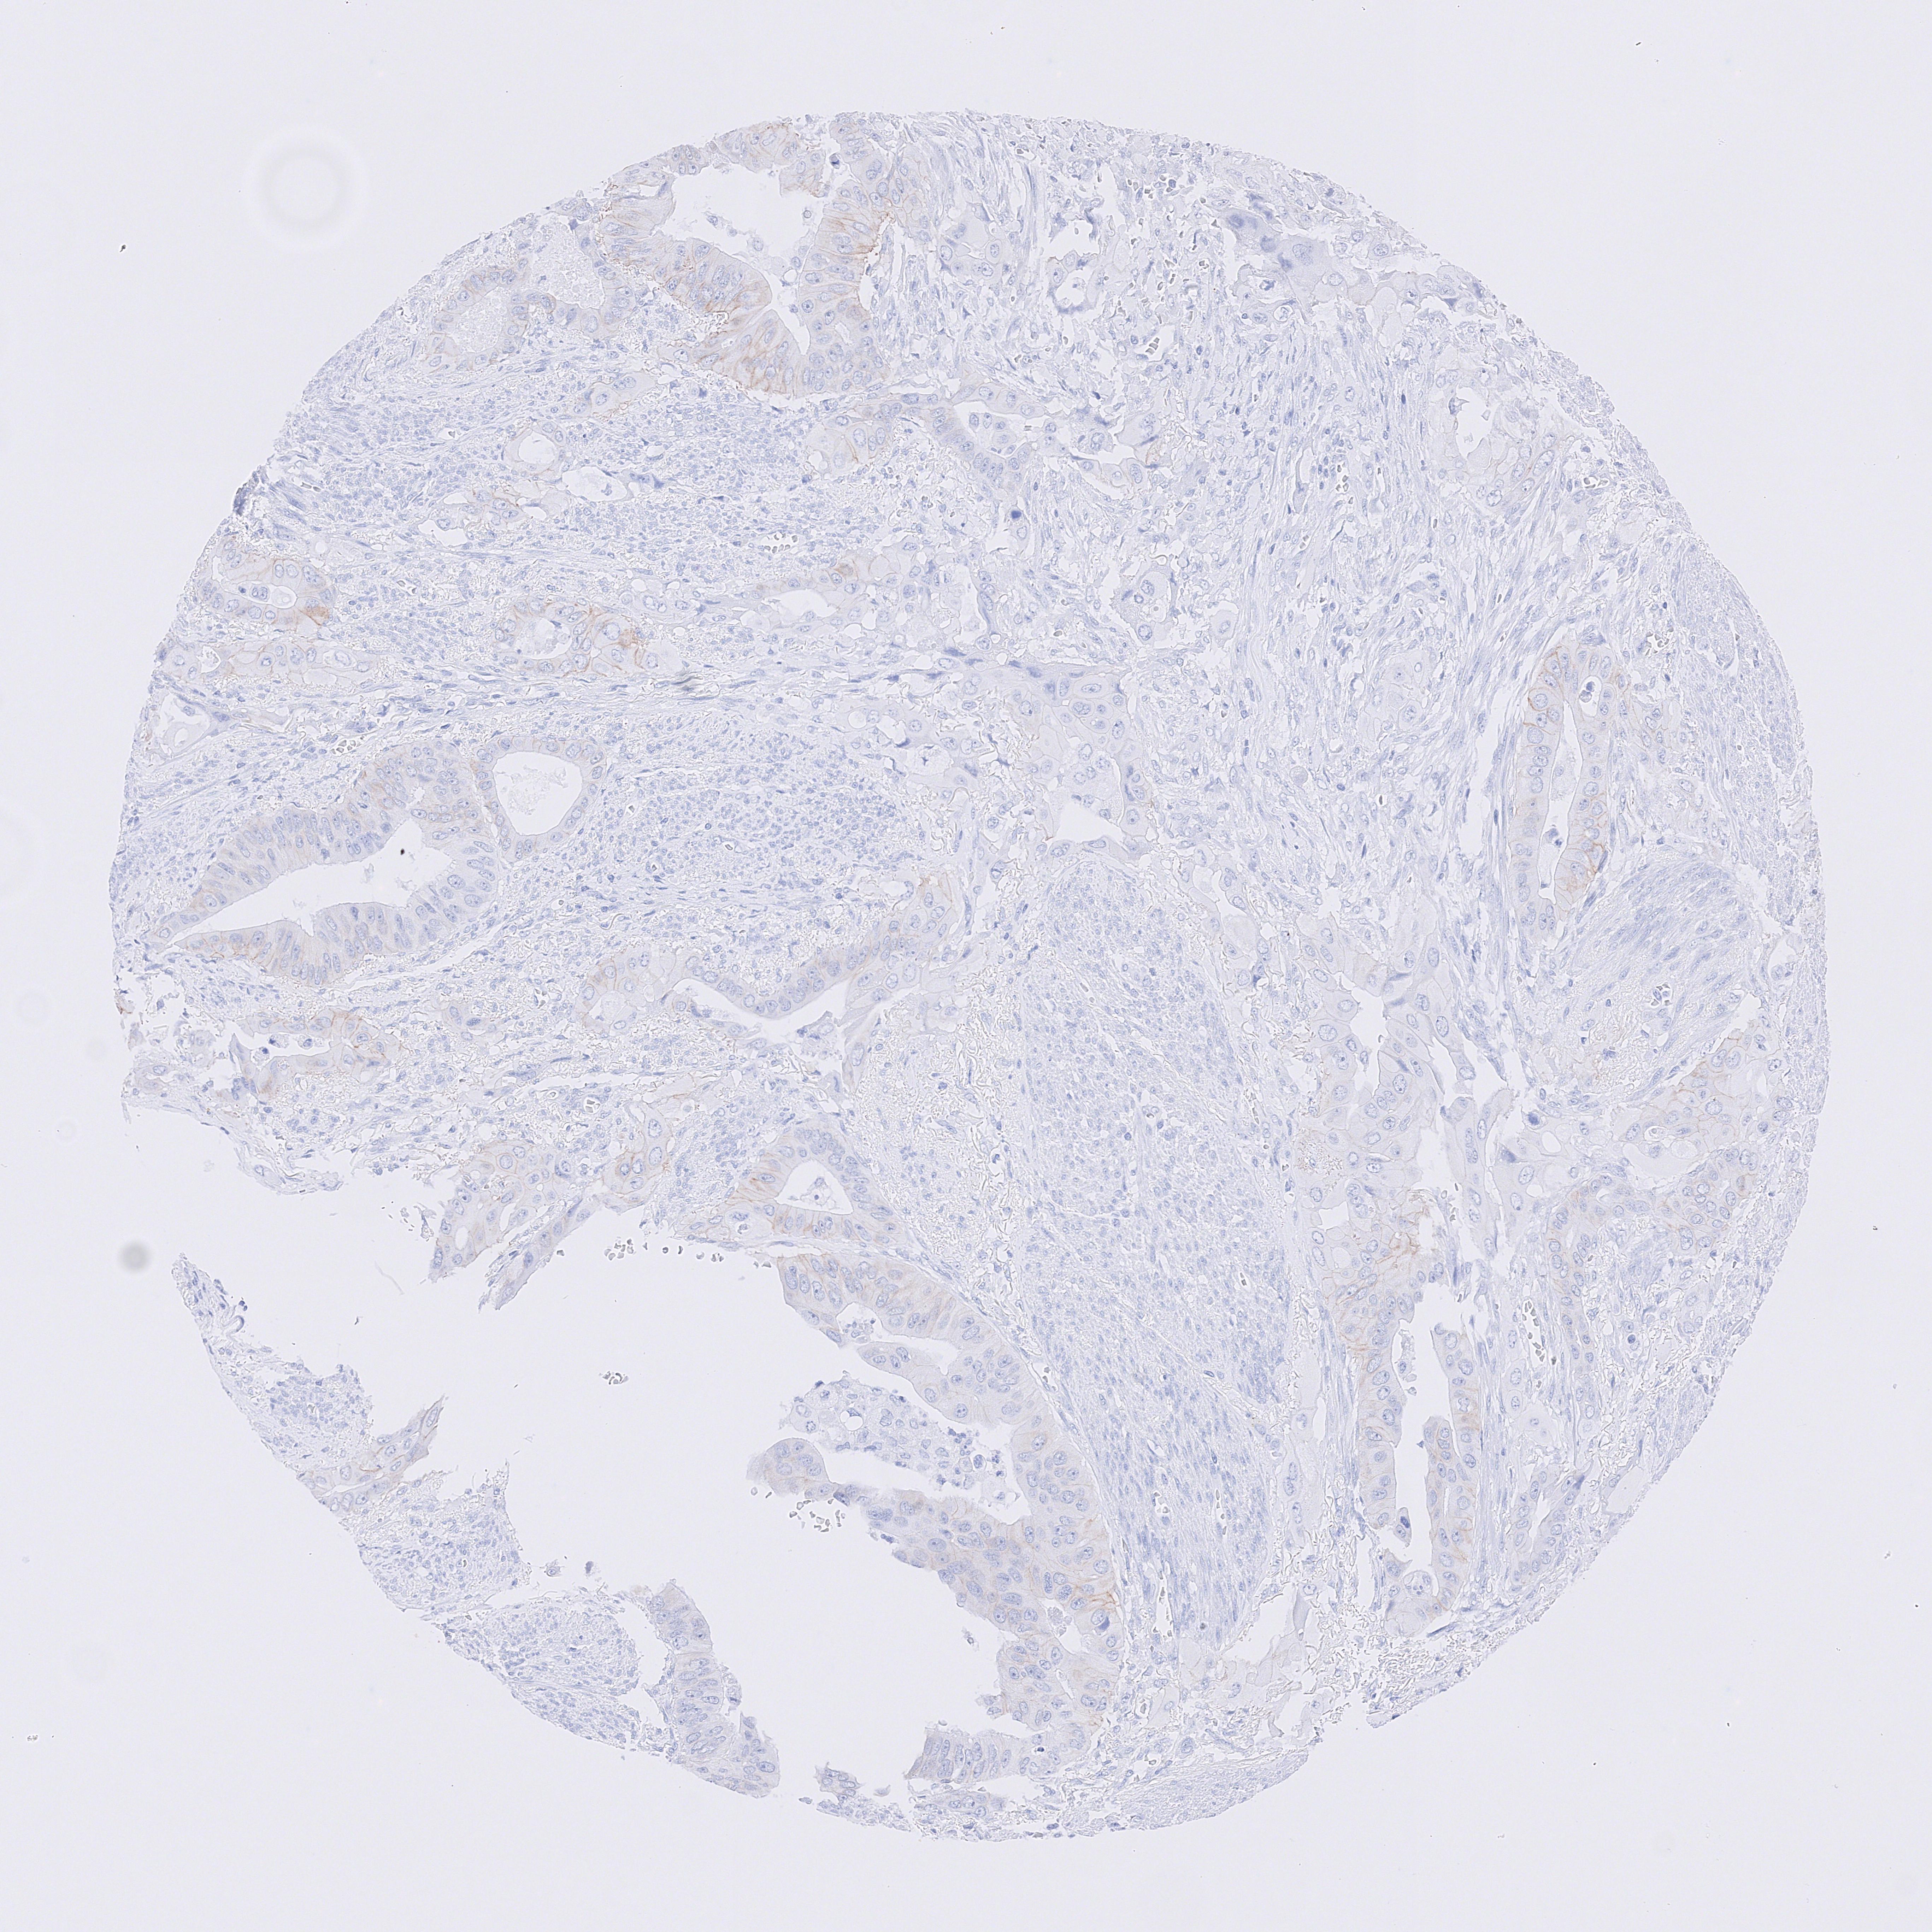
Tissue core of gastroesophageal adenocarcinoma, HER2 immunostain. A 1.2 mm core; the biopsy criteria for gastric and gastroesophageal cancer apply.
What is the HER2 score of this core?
Negative for HER2 by immunohistochemistry (score 0).